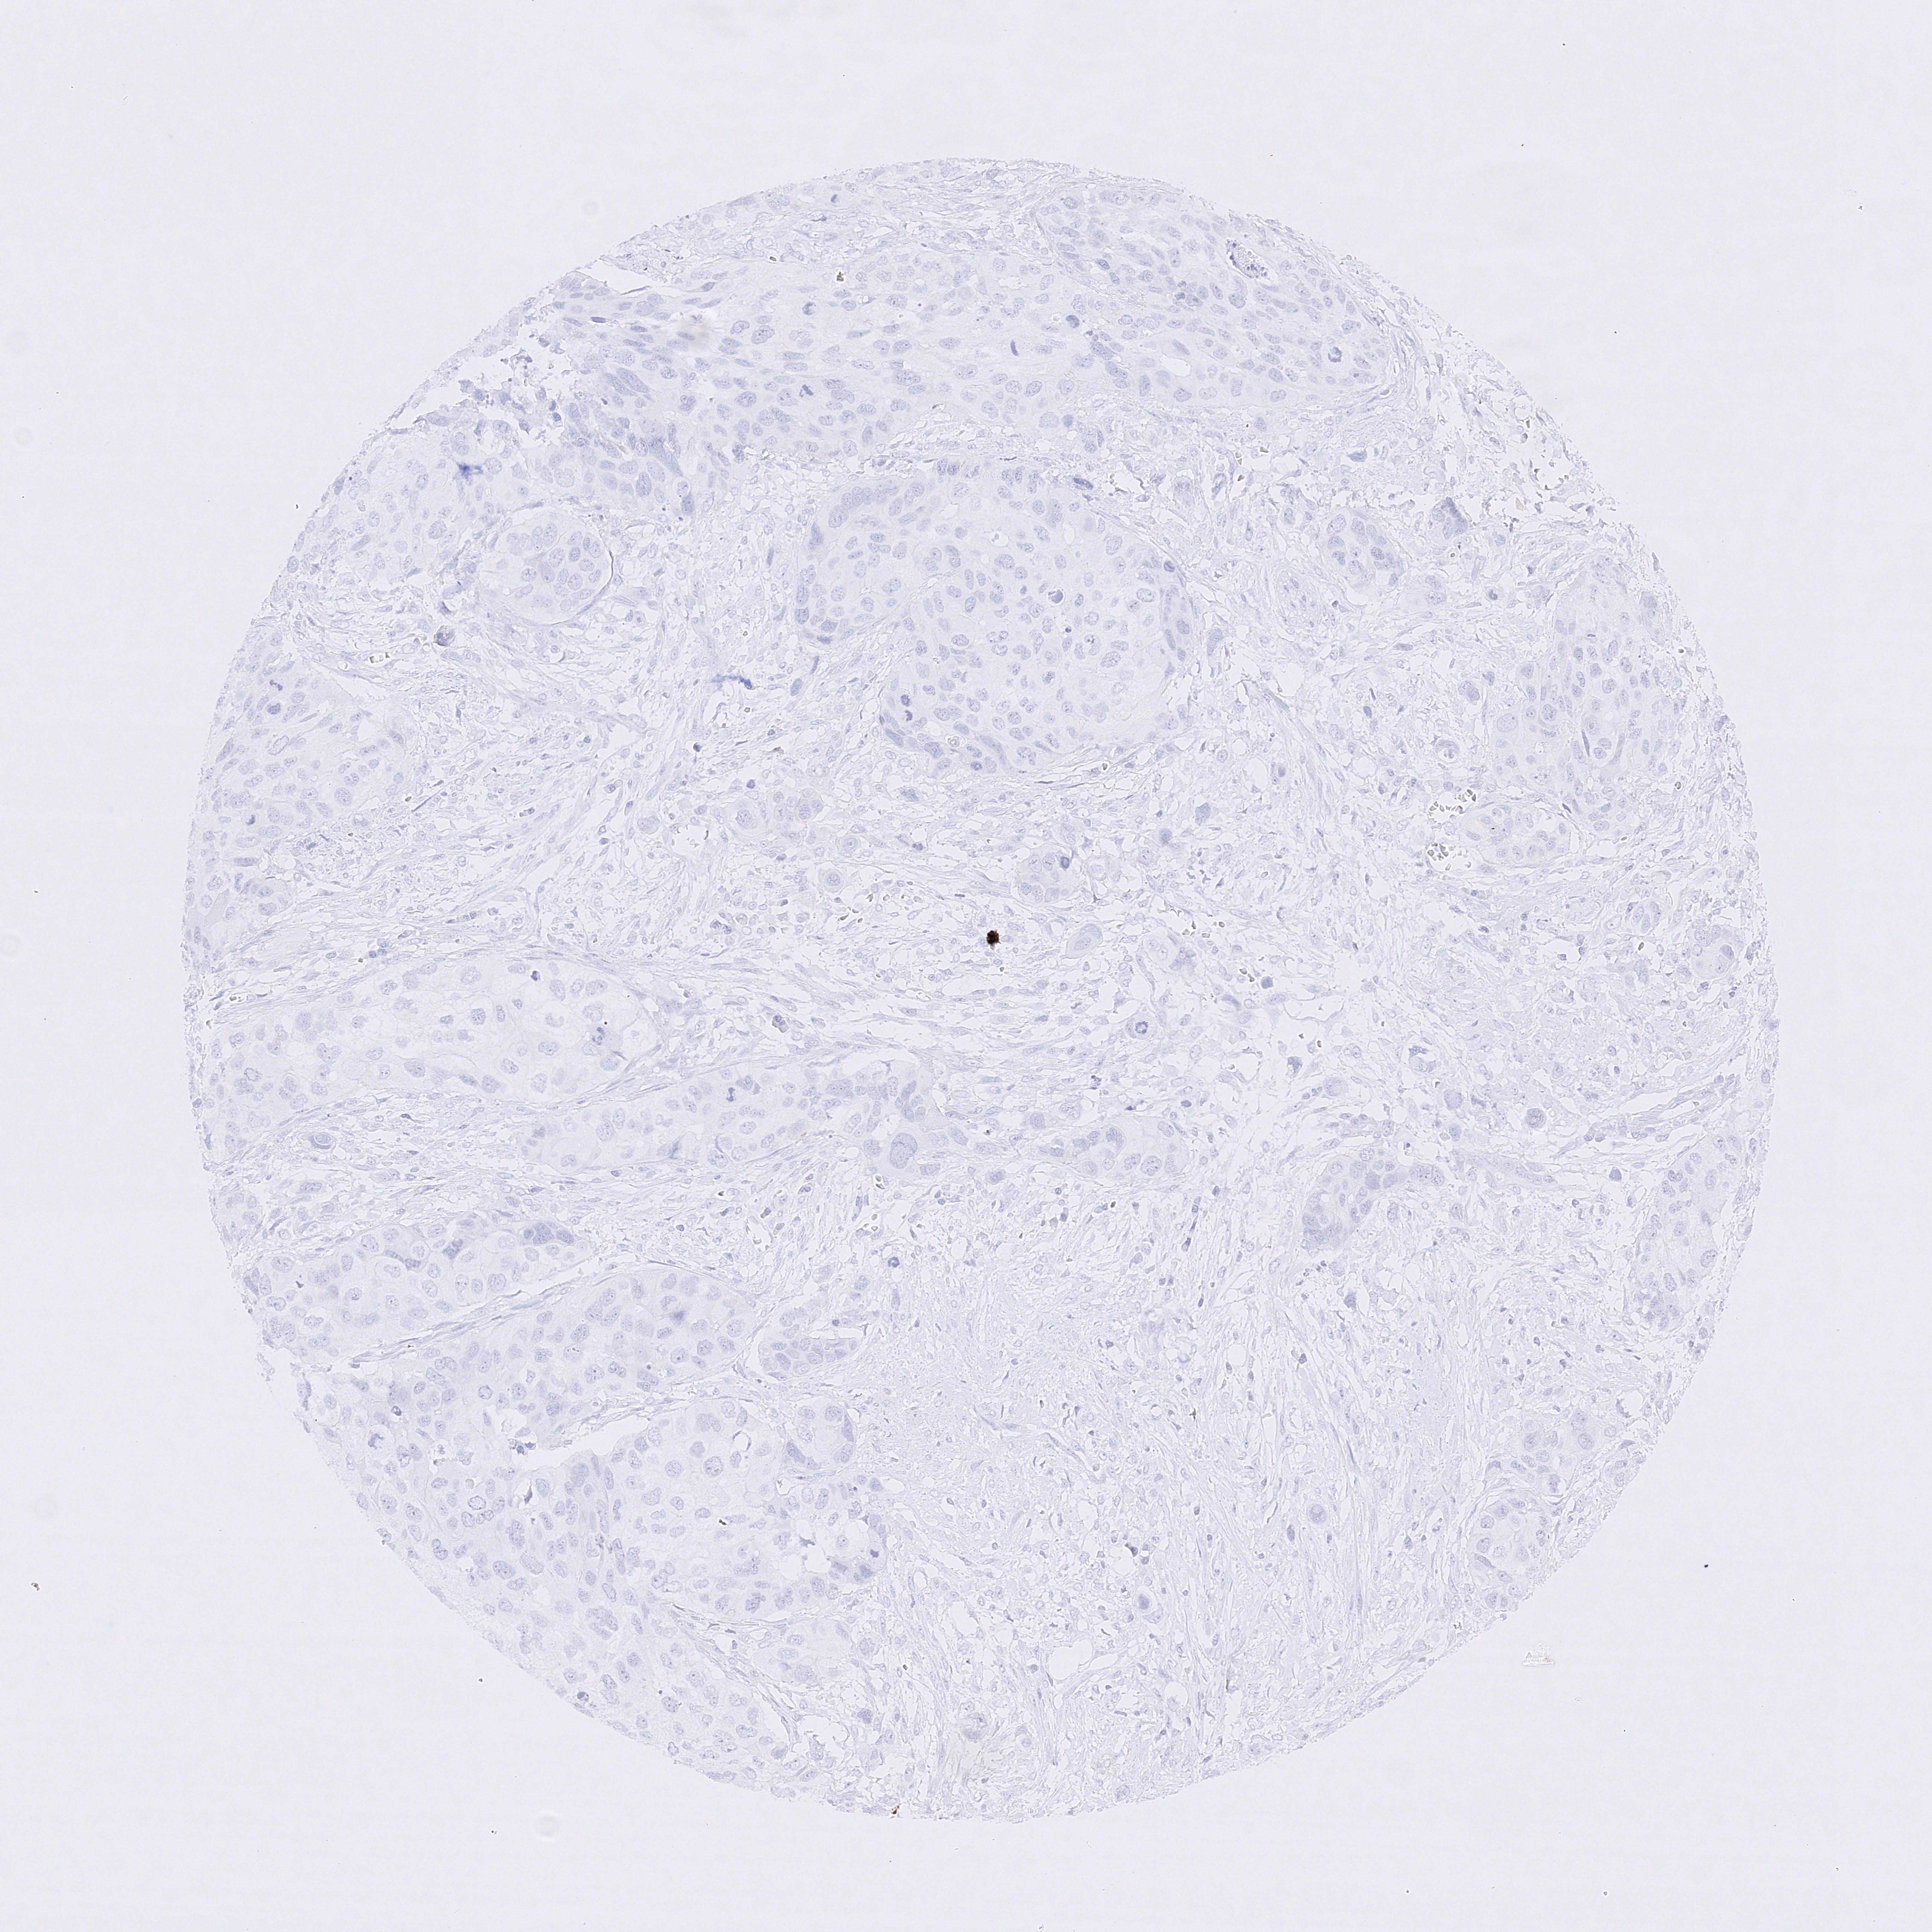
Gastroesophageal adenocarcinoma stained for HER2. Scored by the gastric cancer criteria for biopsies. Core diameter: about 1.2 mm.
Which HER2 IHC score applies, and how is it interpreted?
Negative for HER2 by immunohistochemistry (score 0).